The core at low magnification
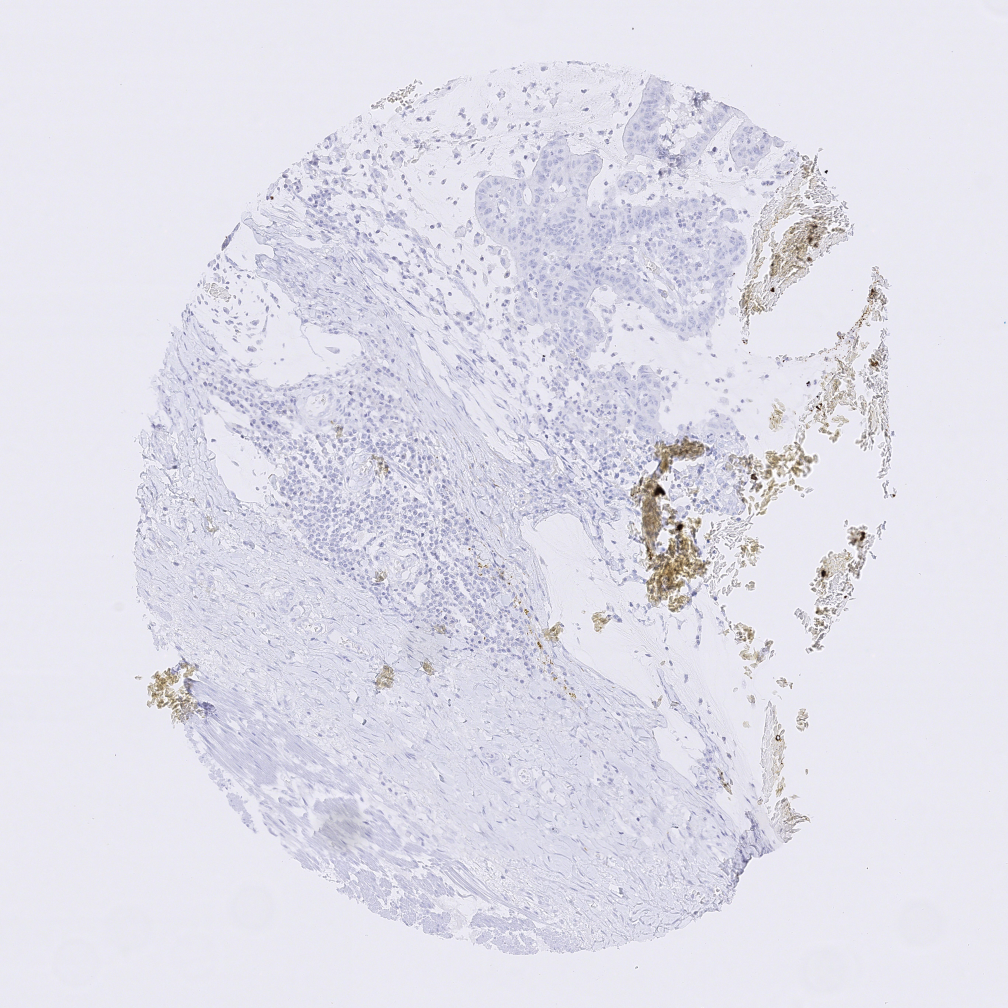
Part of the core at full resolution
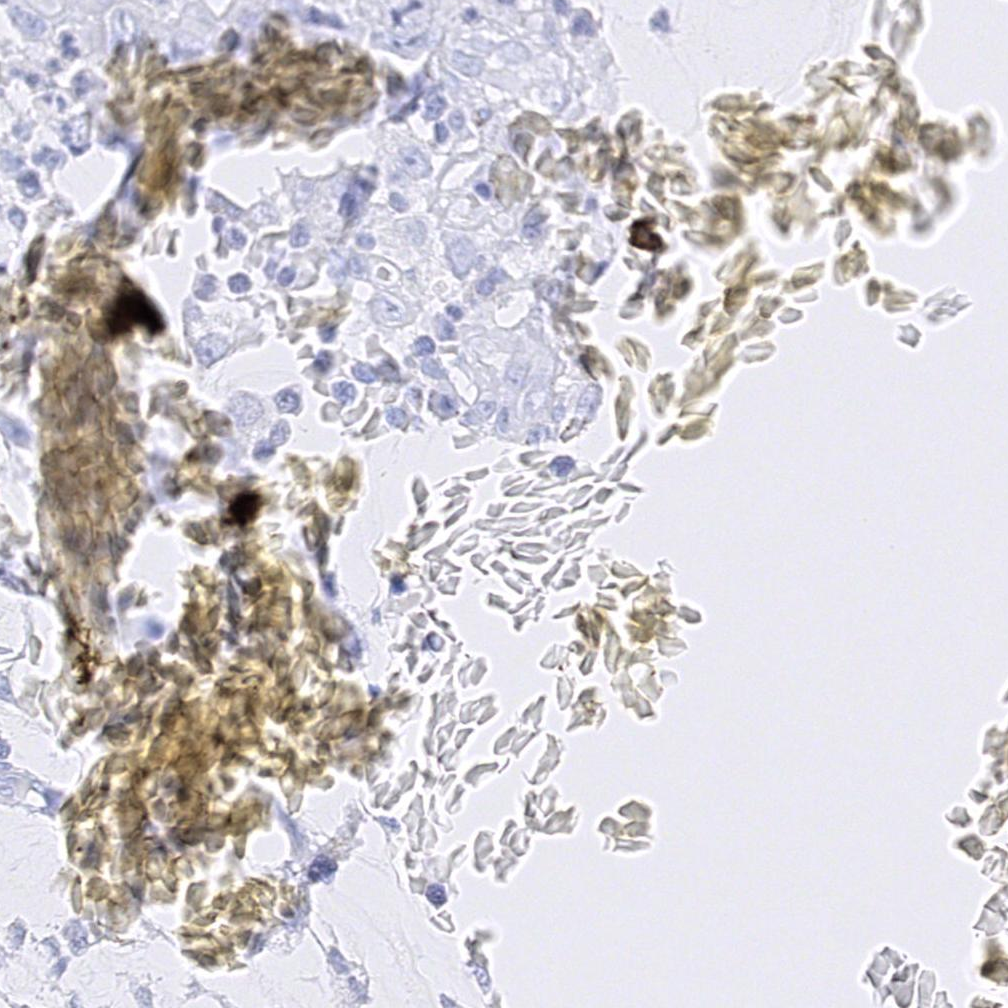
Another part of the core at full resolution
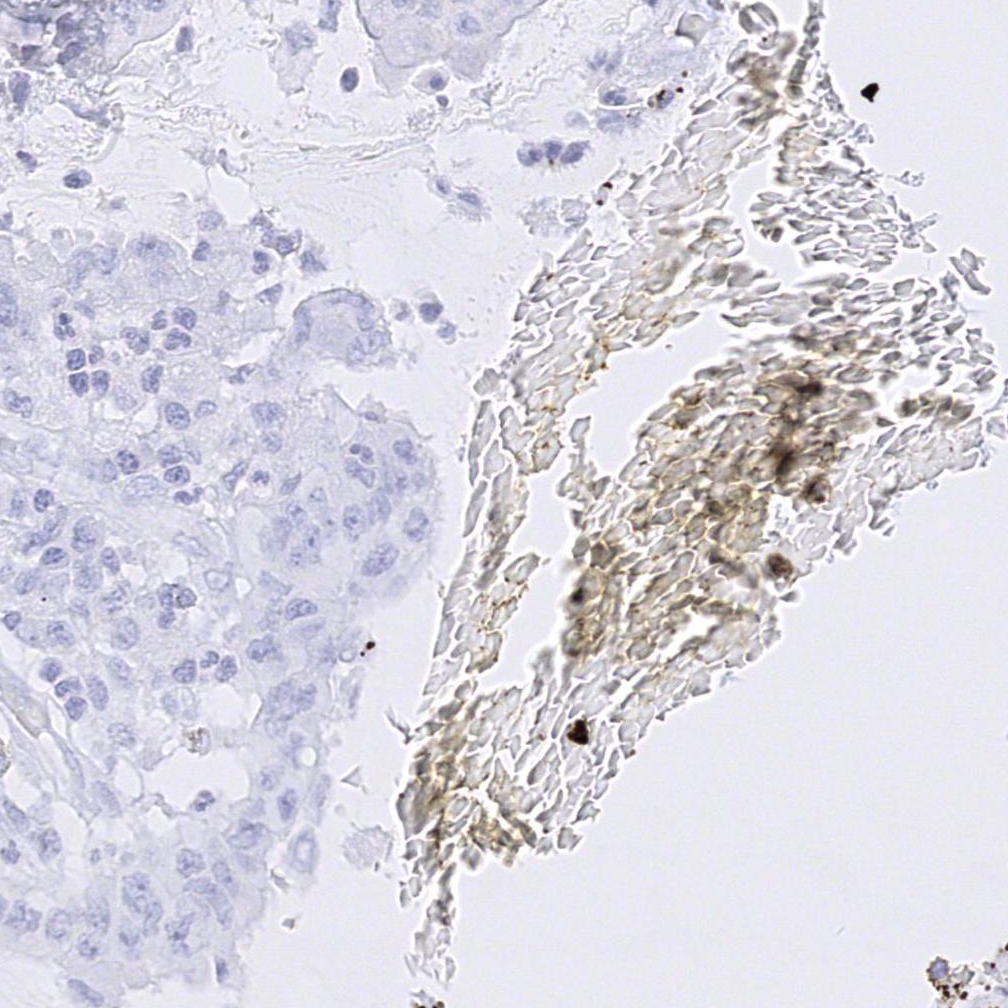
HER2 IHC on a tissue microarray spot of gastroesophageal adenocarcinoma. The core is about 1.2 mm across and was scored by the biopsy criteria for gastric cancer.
{"her2_score": "0", "interpretation": "negative"}